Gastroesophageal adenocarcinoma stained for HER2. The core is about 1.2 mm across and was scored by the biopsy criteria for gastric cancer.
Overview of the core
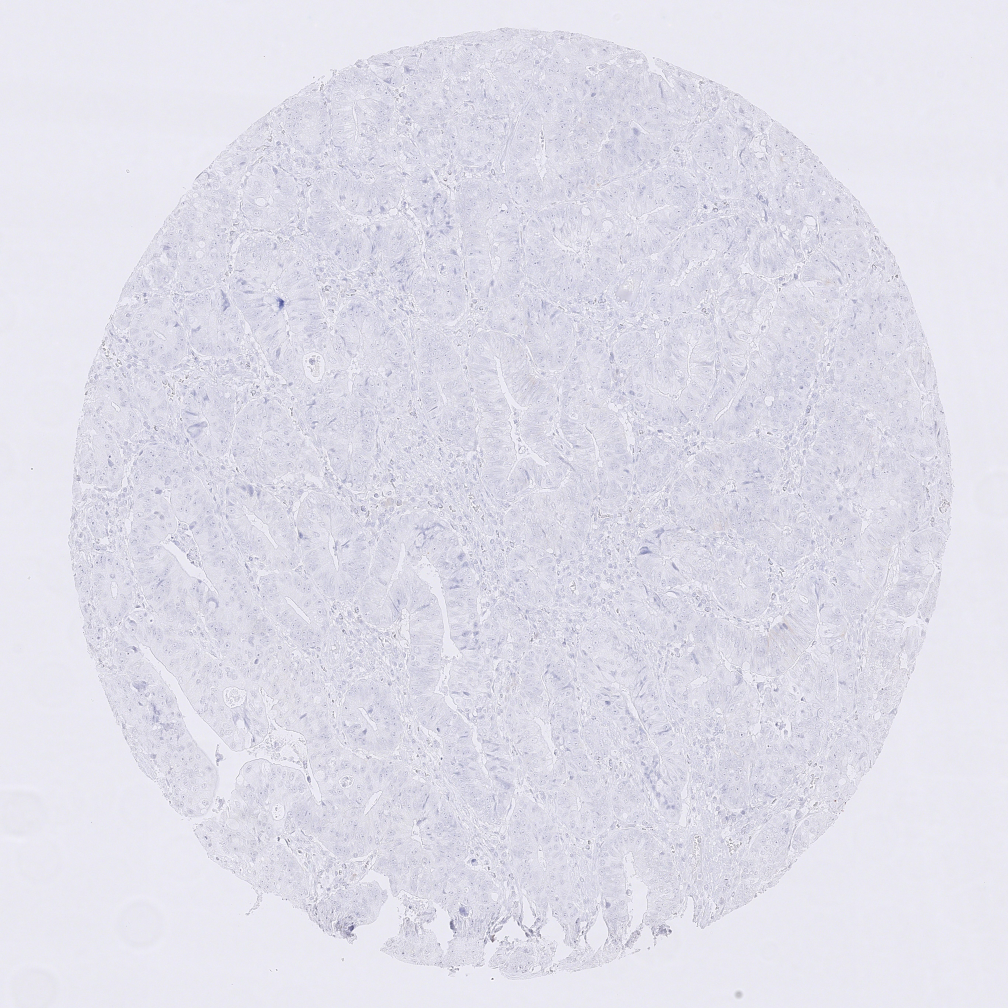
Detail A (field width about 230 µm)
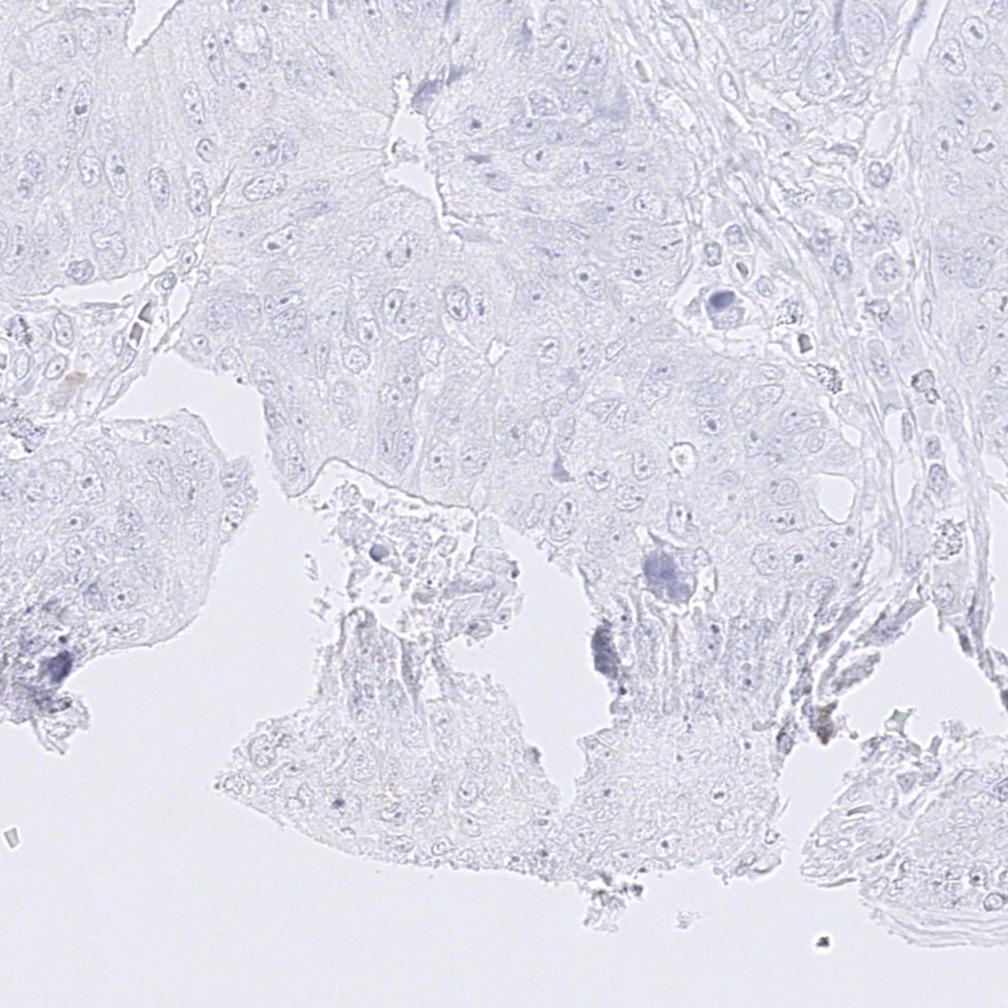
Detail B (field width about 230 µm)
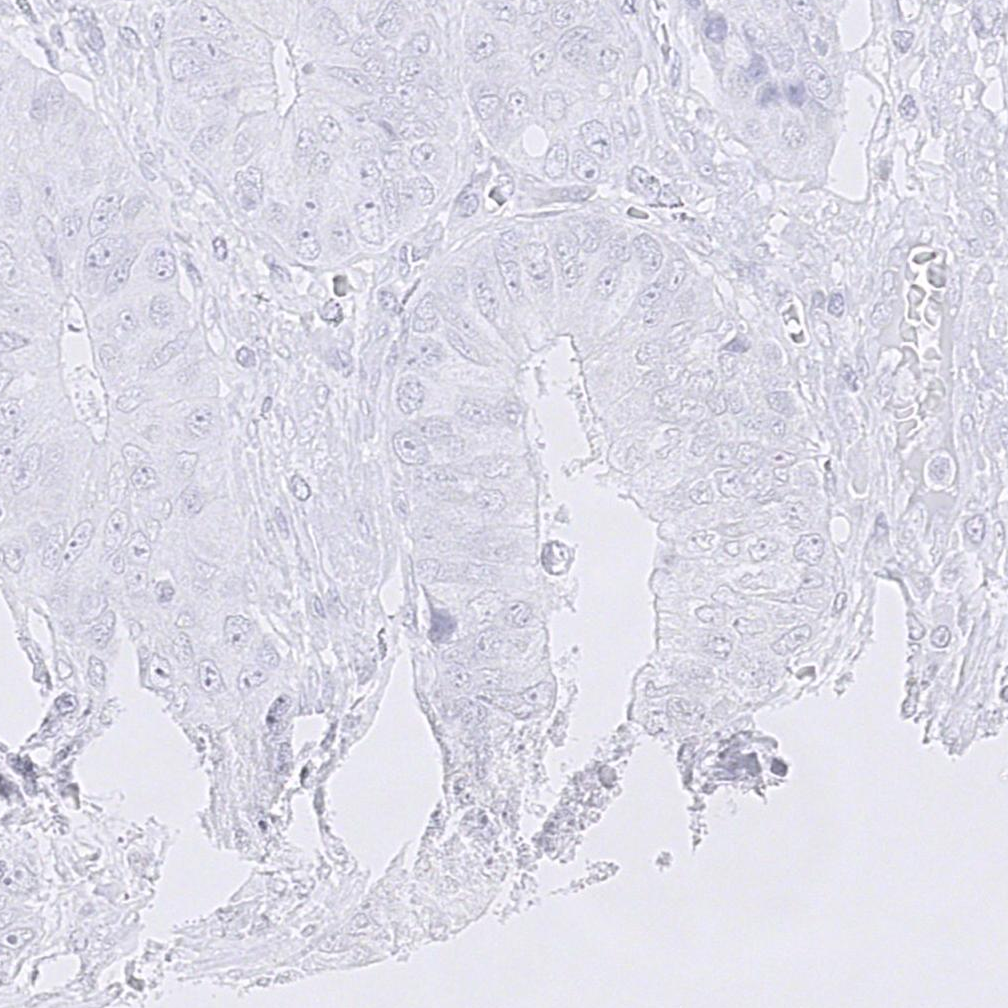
IHC score: 0
Interpretation: negative